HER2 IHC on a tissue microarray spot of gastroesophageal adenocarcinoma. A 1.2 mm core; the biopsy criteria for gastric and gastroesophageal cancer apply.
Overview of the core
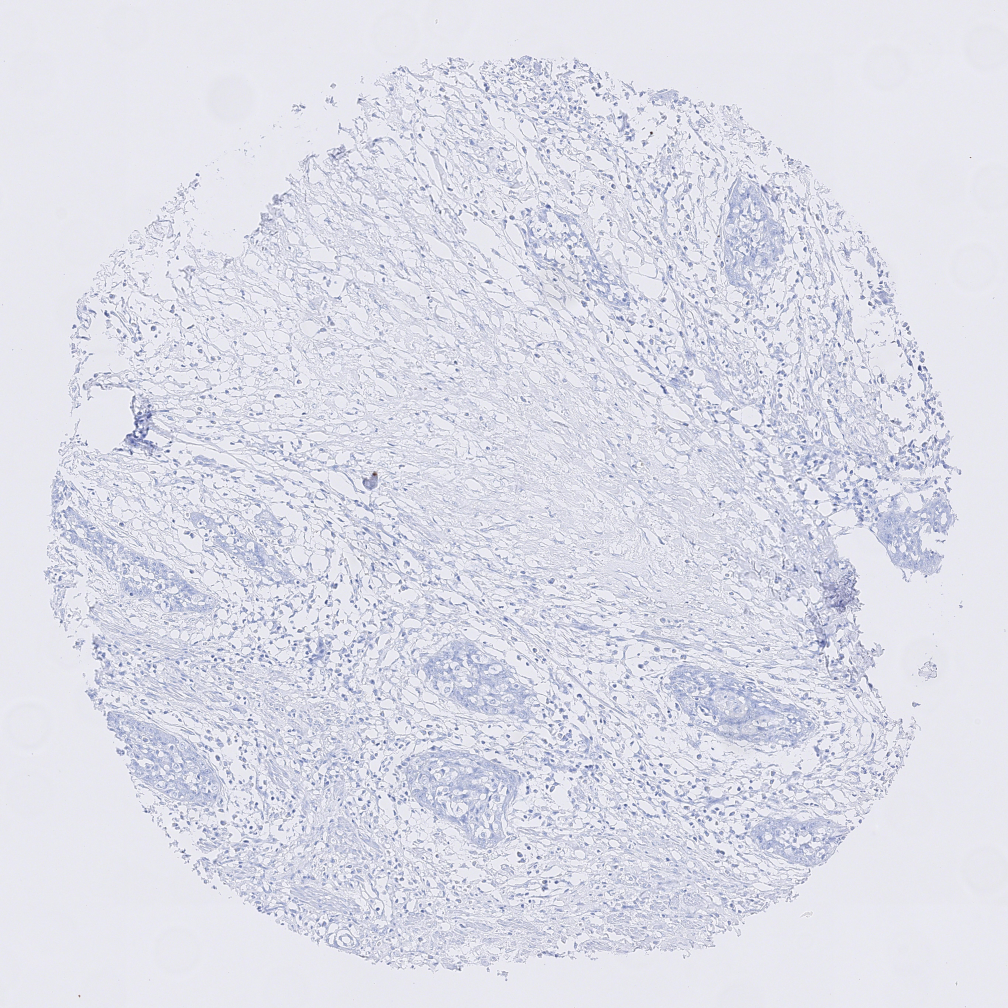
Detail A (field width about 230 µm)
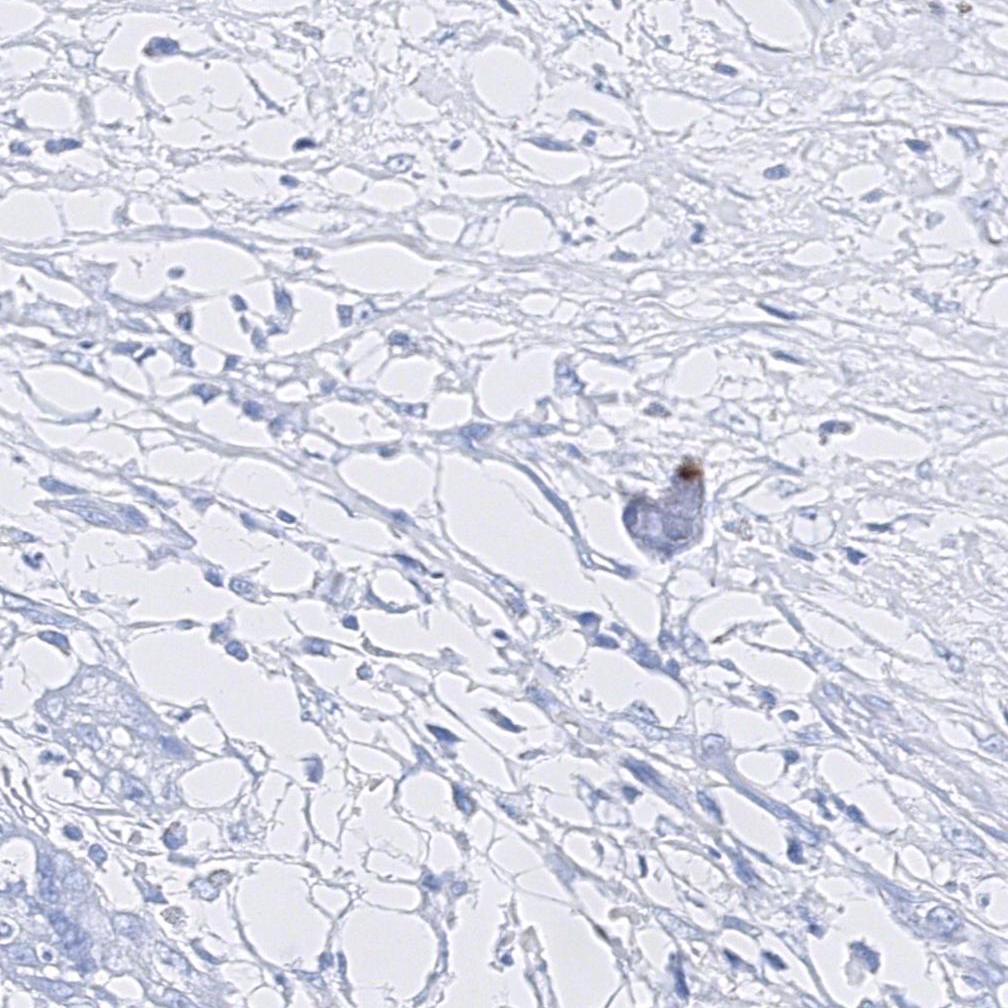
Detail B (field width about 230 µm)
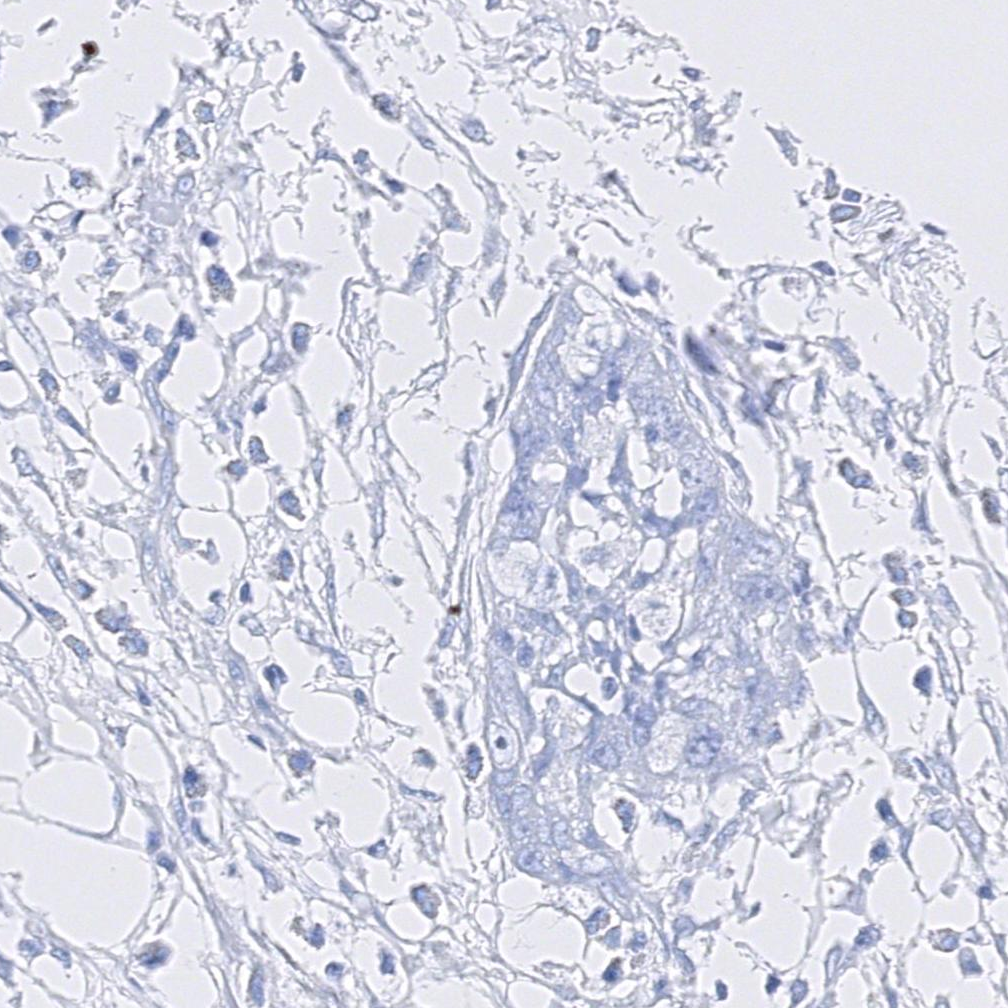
{"her2_status": "negative"}